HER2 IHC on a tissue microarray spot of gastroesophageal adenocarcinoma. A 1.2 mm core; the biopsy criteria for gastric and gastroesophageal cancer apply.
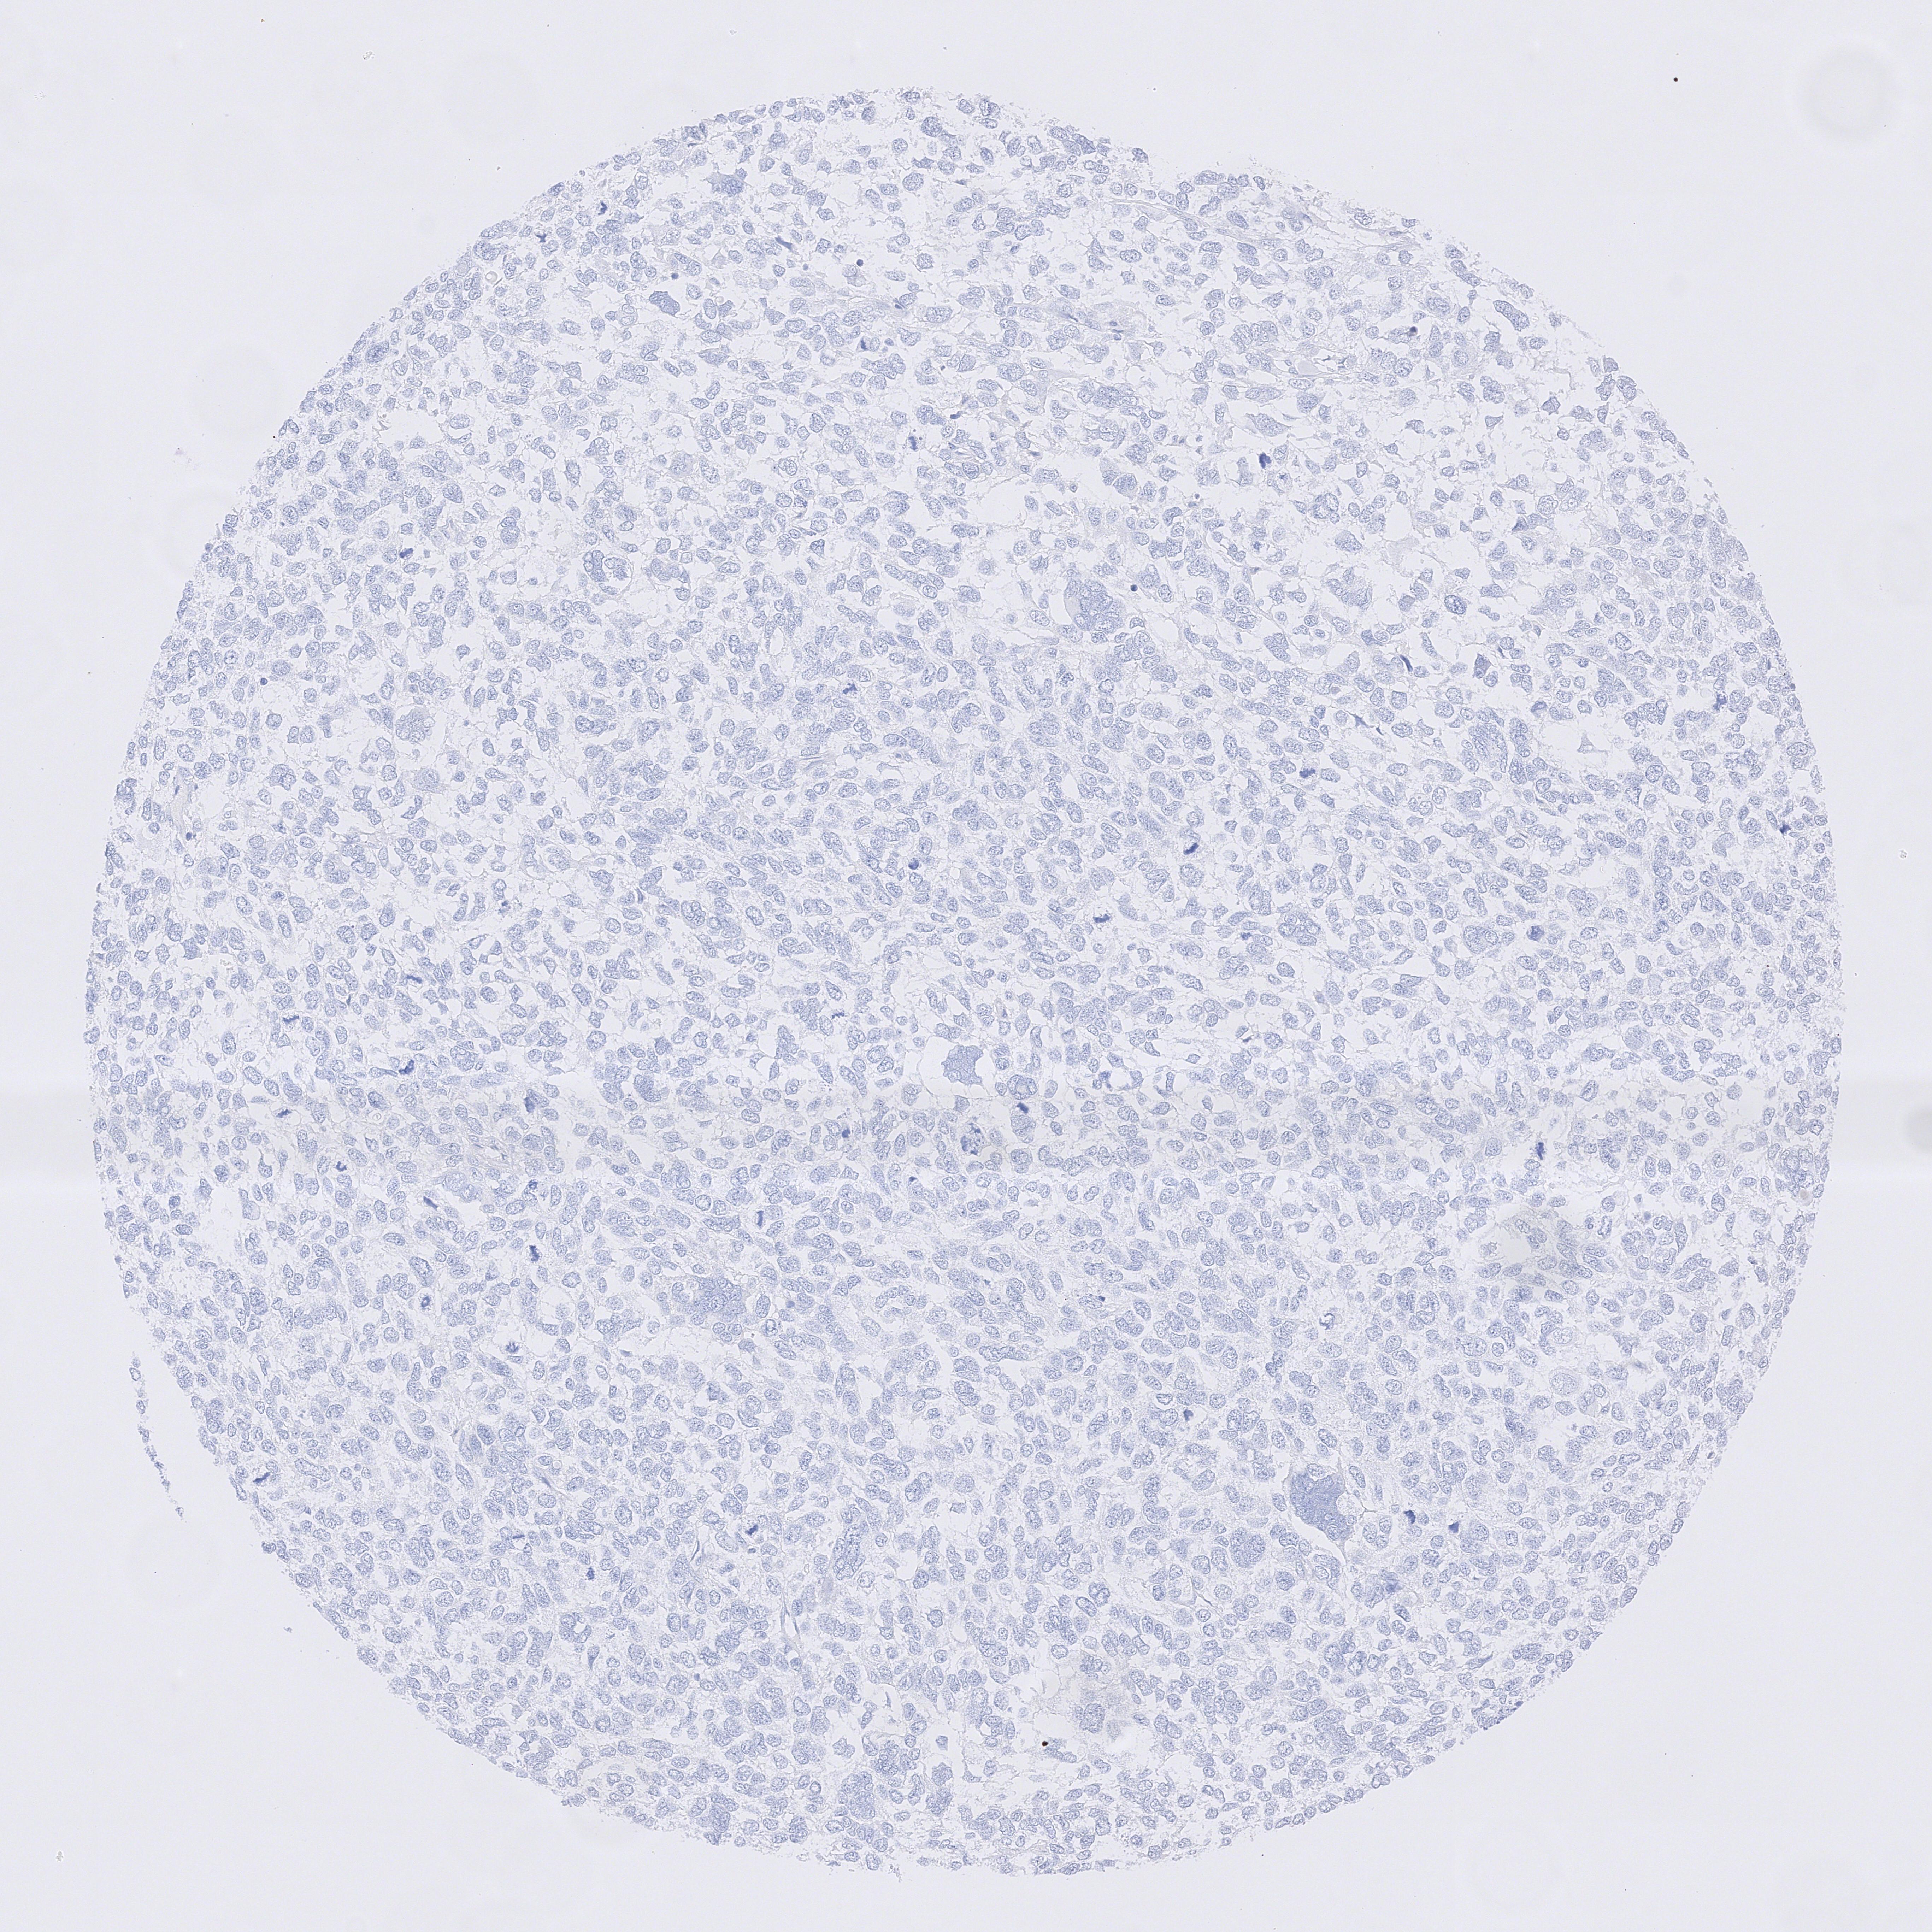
{"her2_status": "negative"}